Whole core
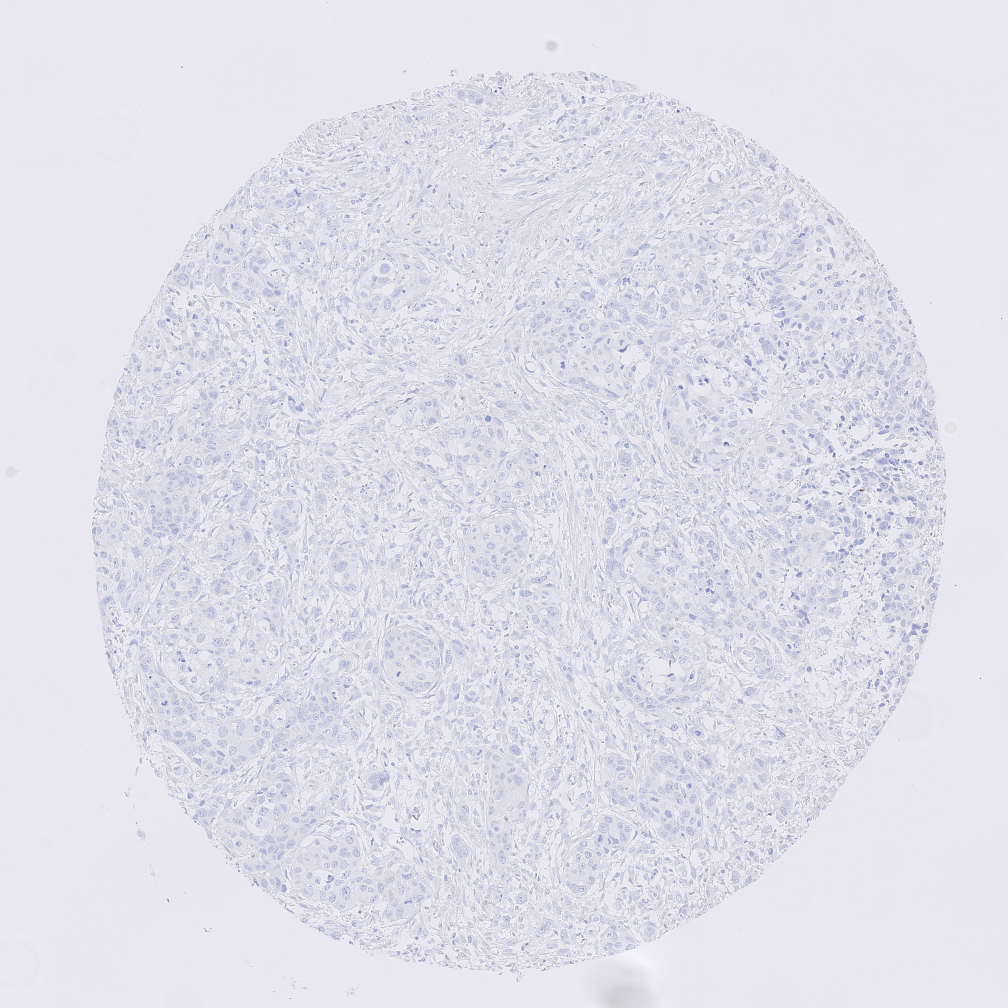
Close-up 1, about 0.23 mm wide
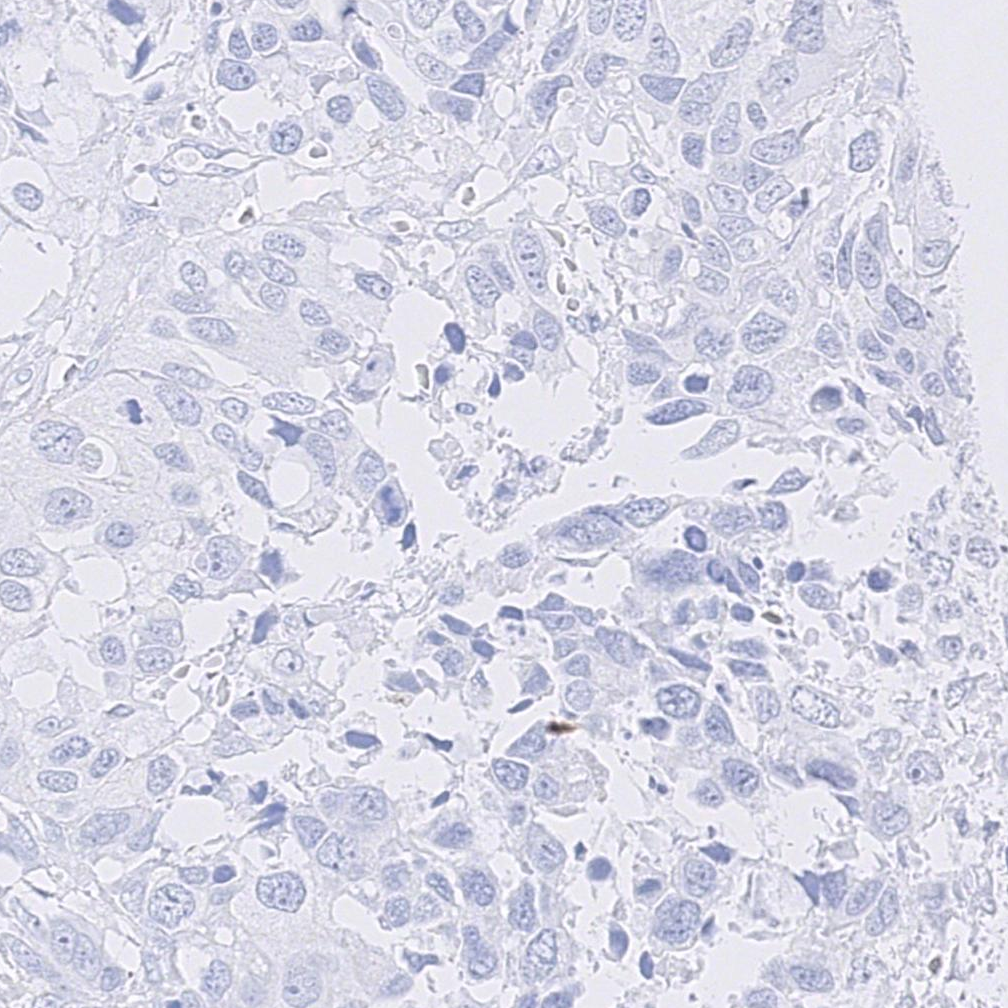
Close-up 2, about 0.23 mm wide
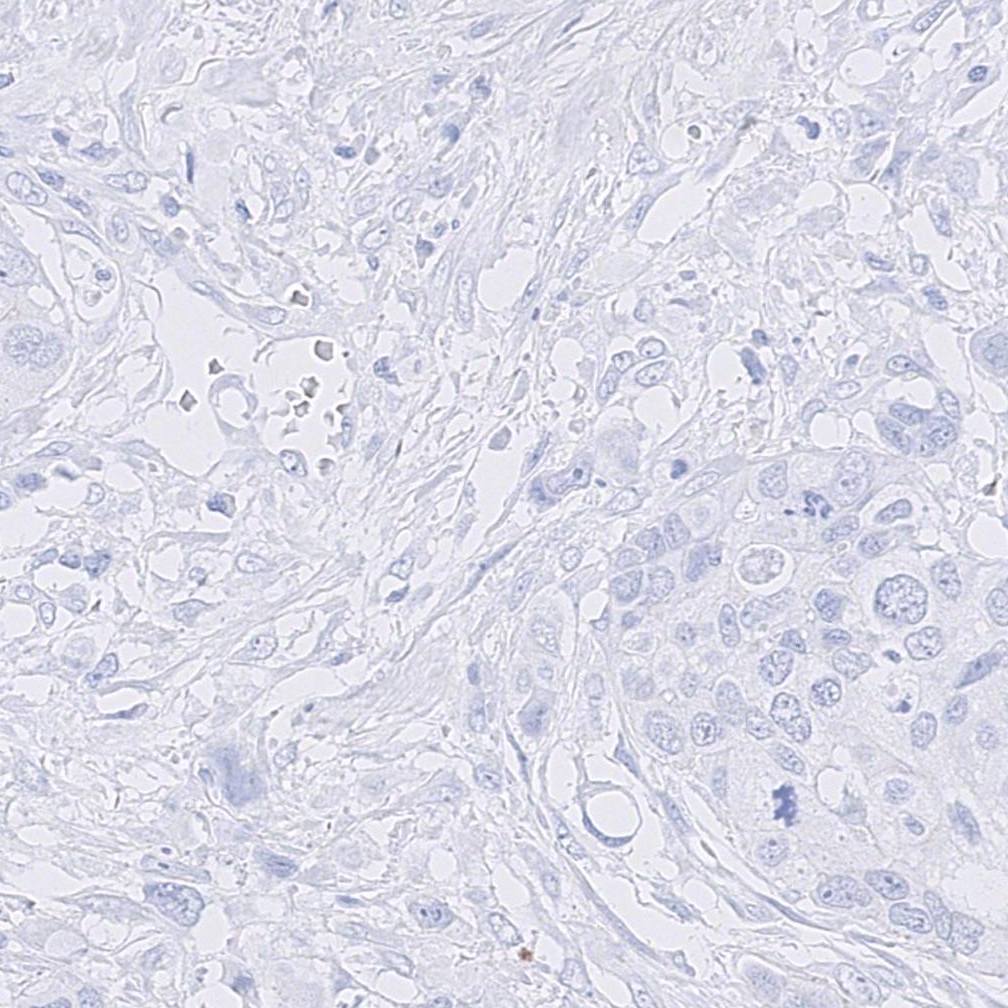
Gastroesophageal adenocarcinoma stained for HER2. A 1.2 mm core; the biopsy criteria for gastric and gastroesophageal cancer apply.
Negative for HER2 by immunohistochemistry (score 0).